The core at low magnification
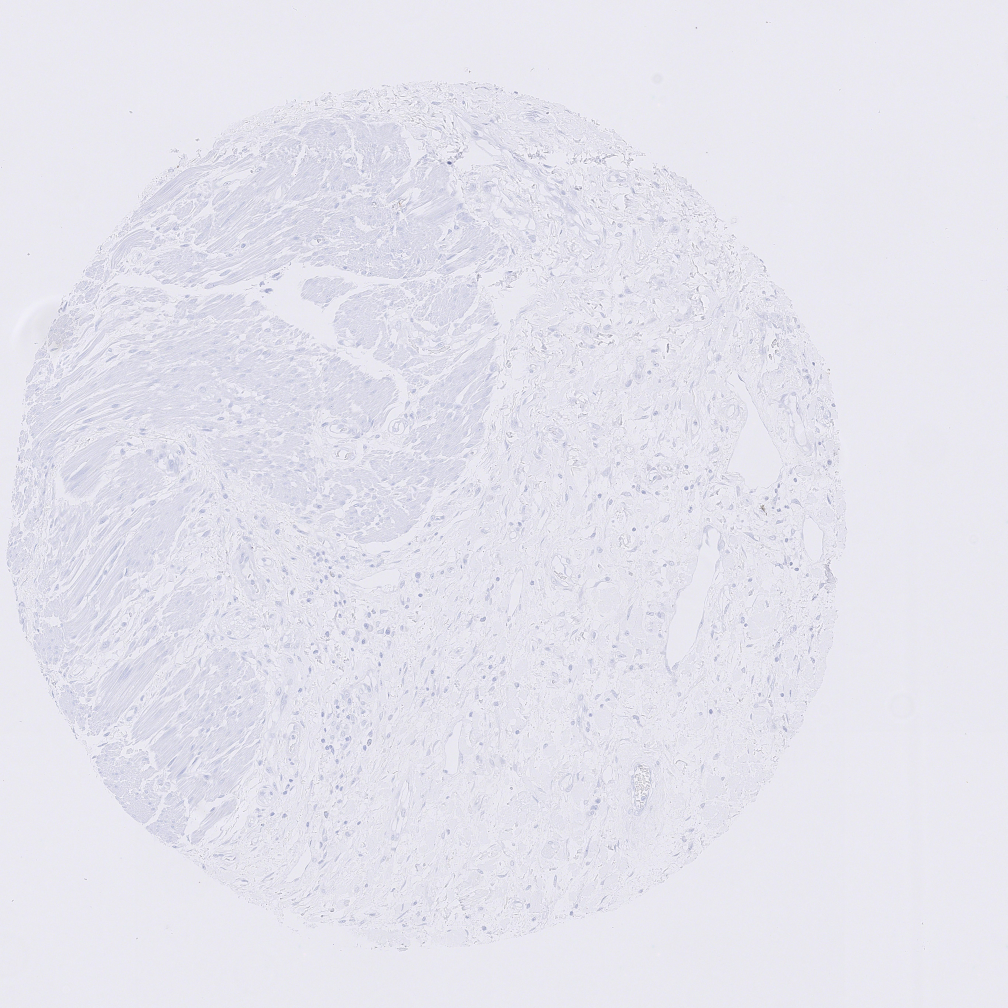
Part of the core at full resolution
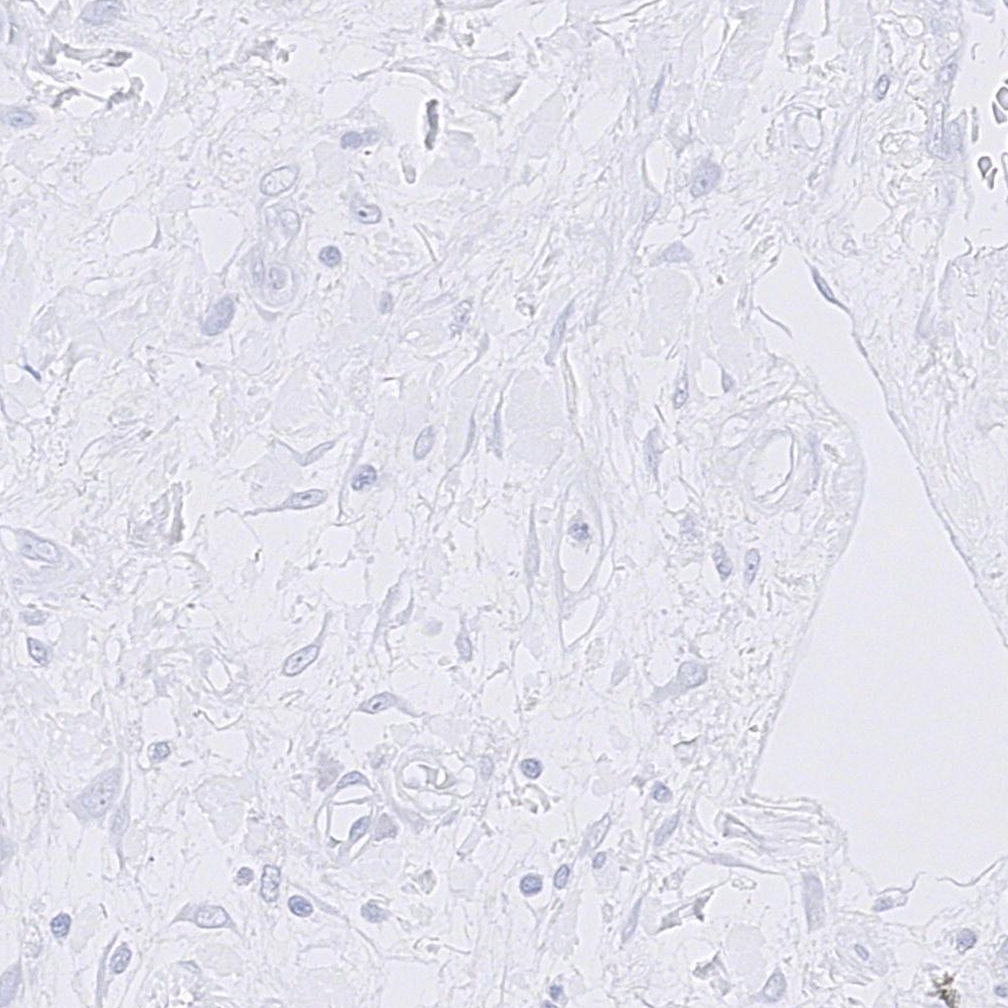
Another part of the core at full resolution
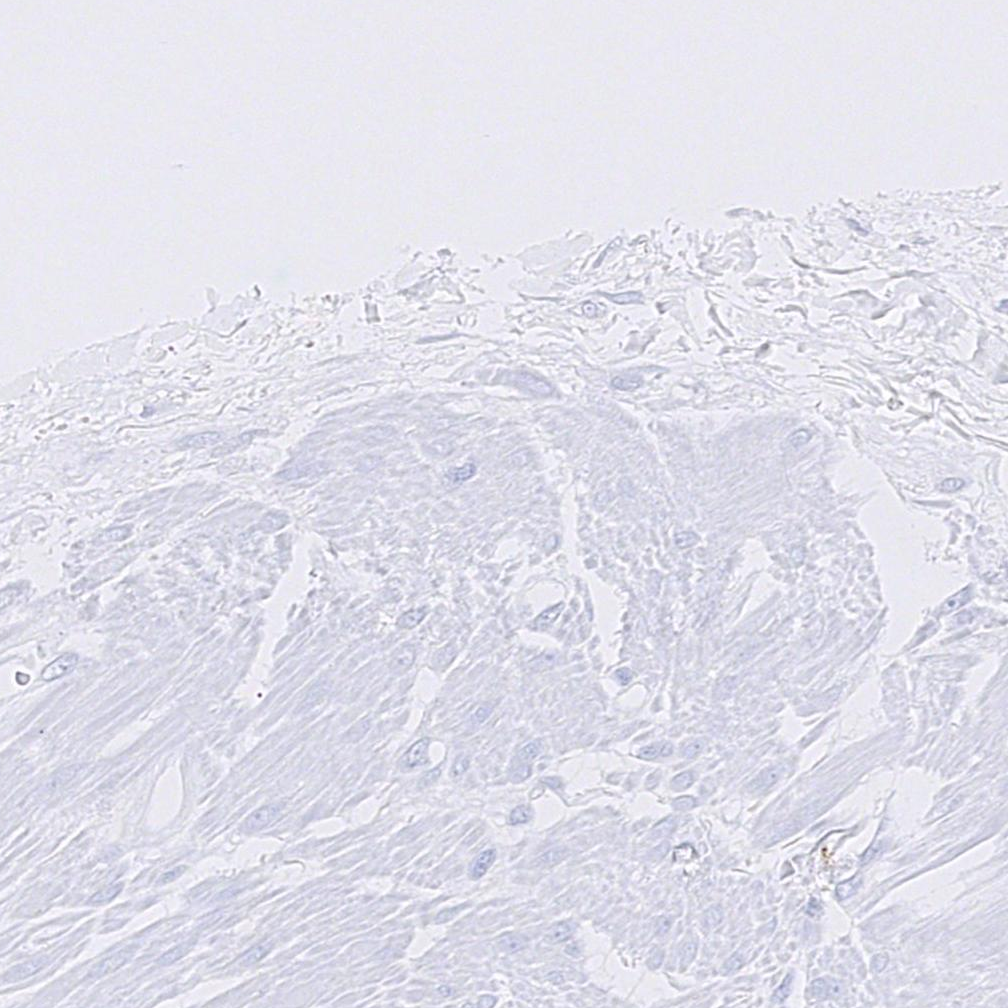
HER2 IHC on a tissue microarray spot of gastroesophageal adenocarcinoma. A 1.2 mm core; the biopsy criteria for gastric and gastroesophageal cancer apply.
IHC score: 0
Interpretation: negative